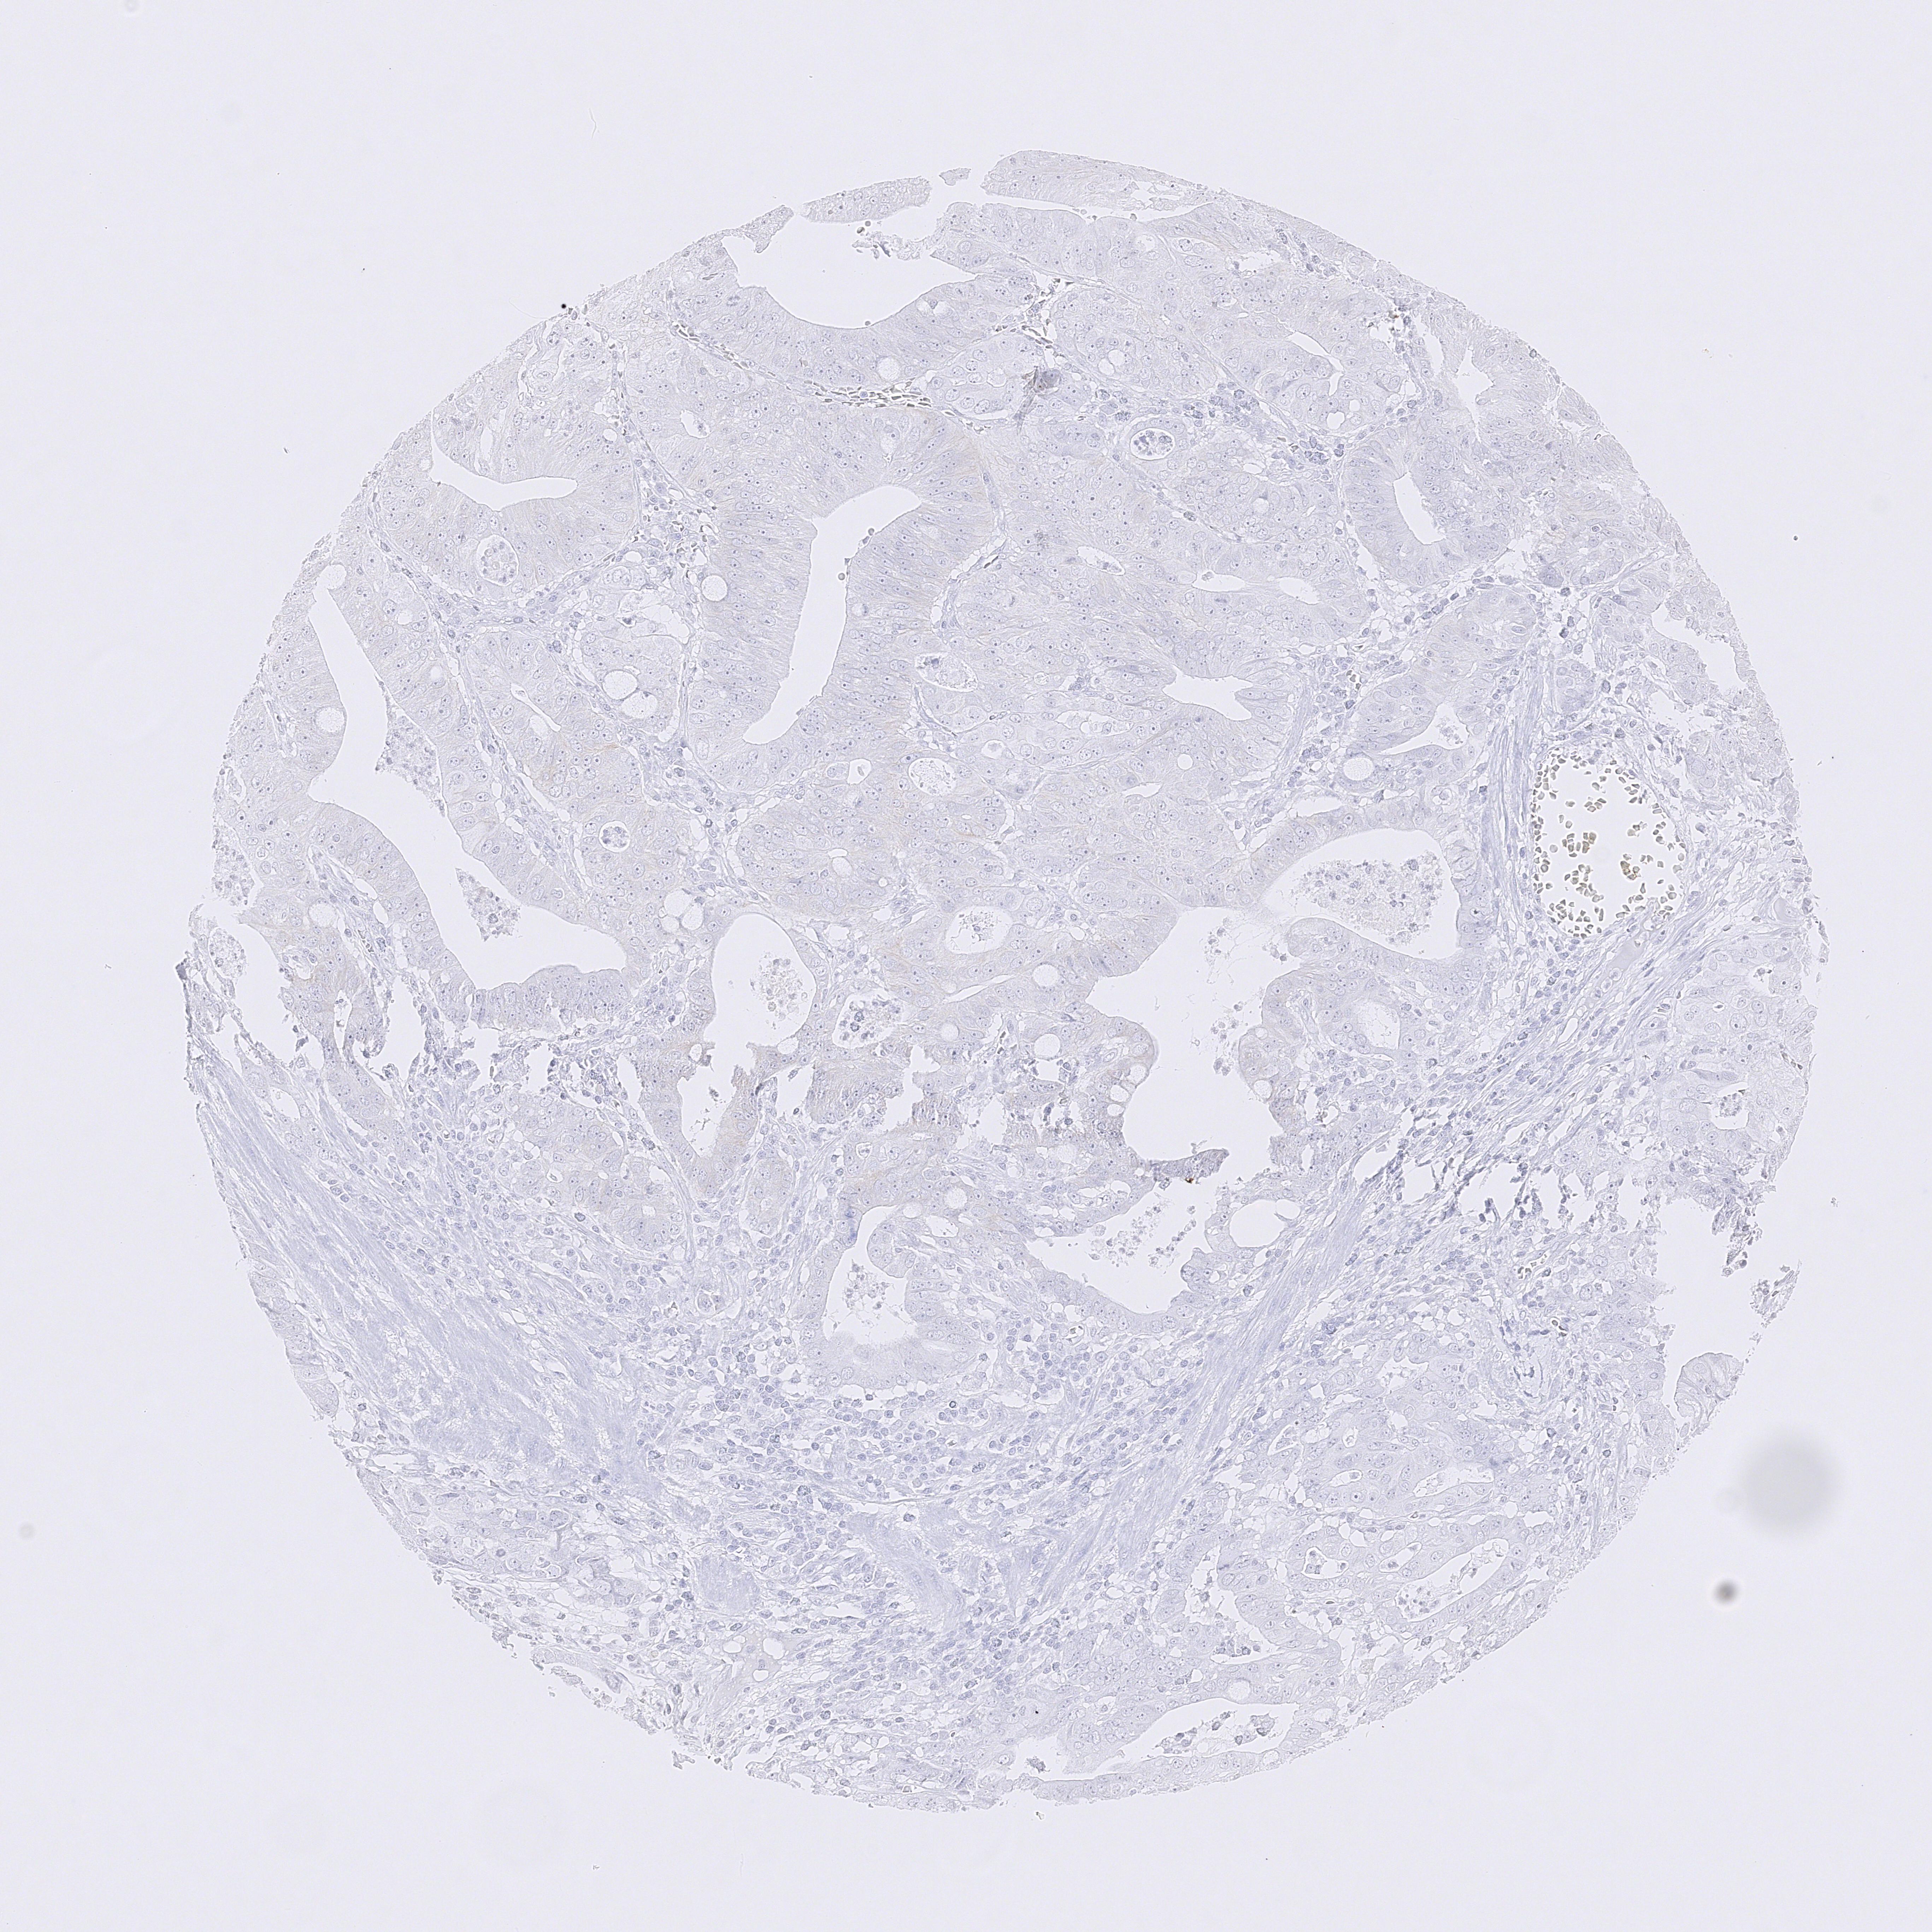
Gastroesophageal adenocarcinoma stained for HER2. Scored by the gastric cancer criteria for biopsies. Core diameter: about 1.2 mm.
Score 0, which is negative.